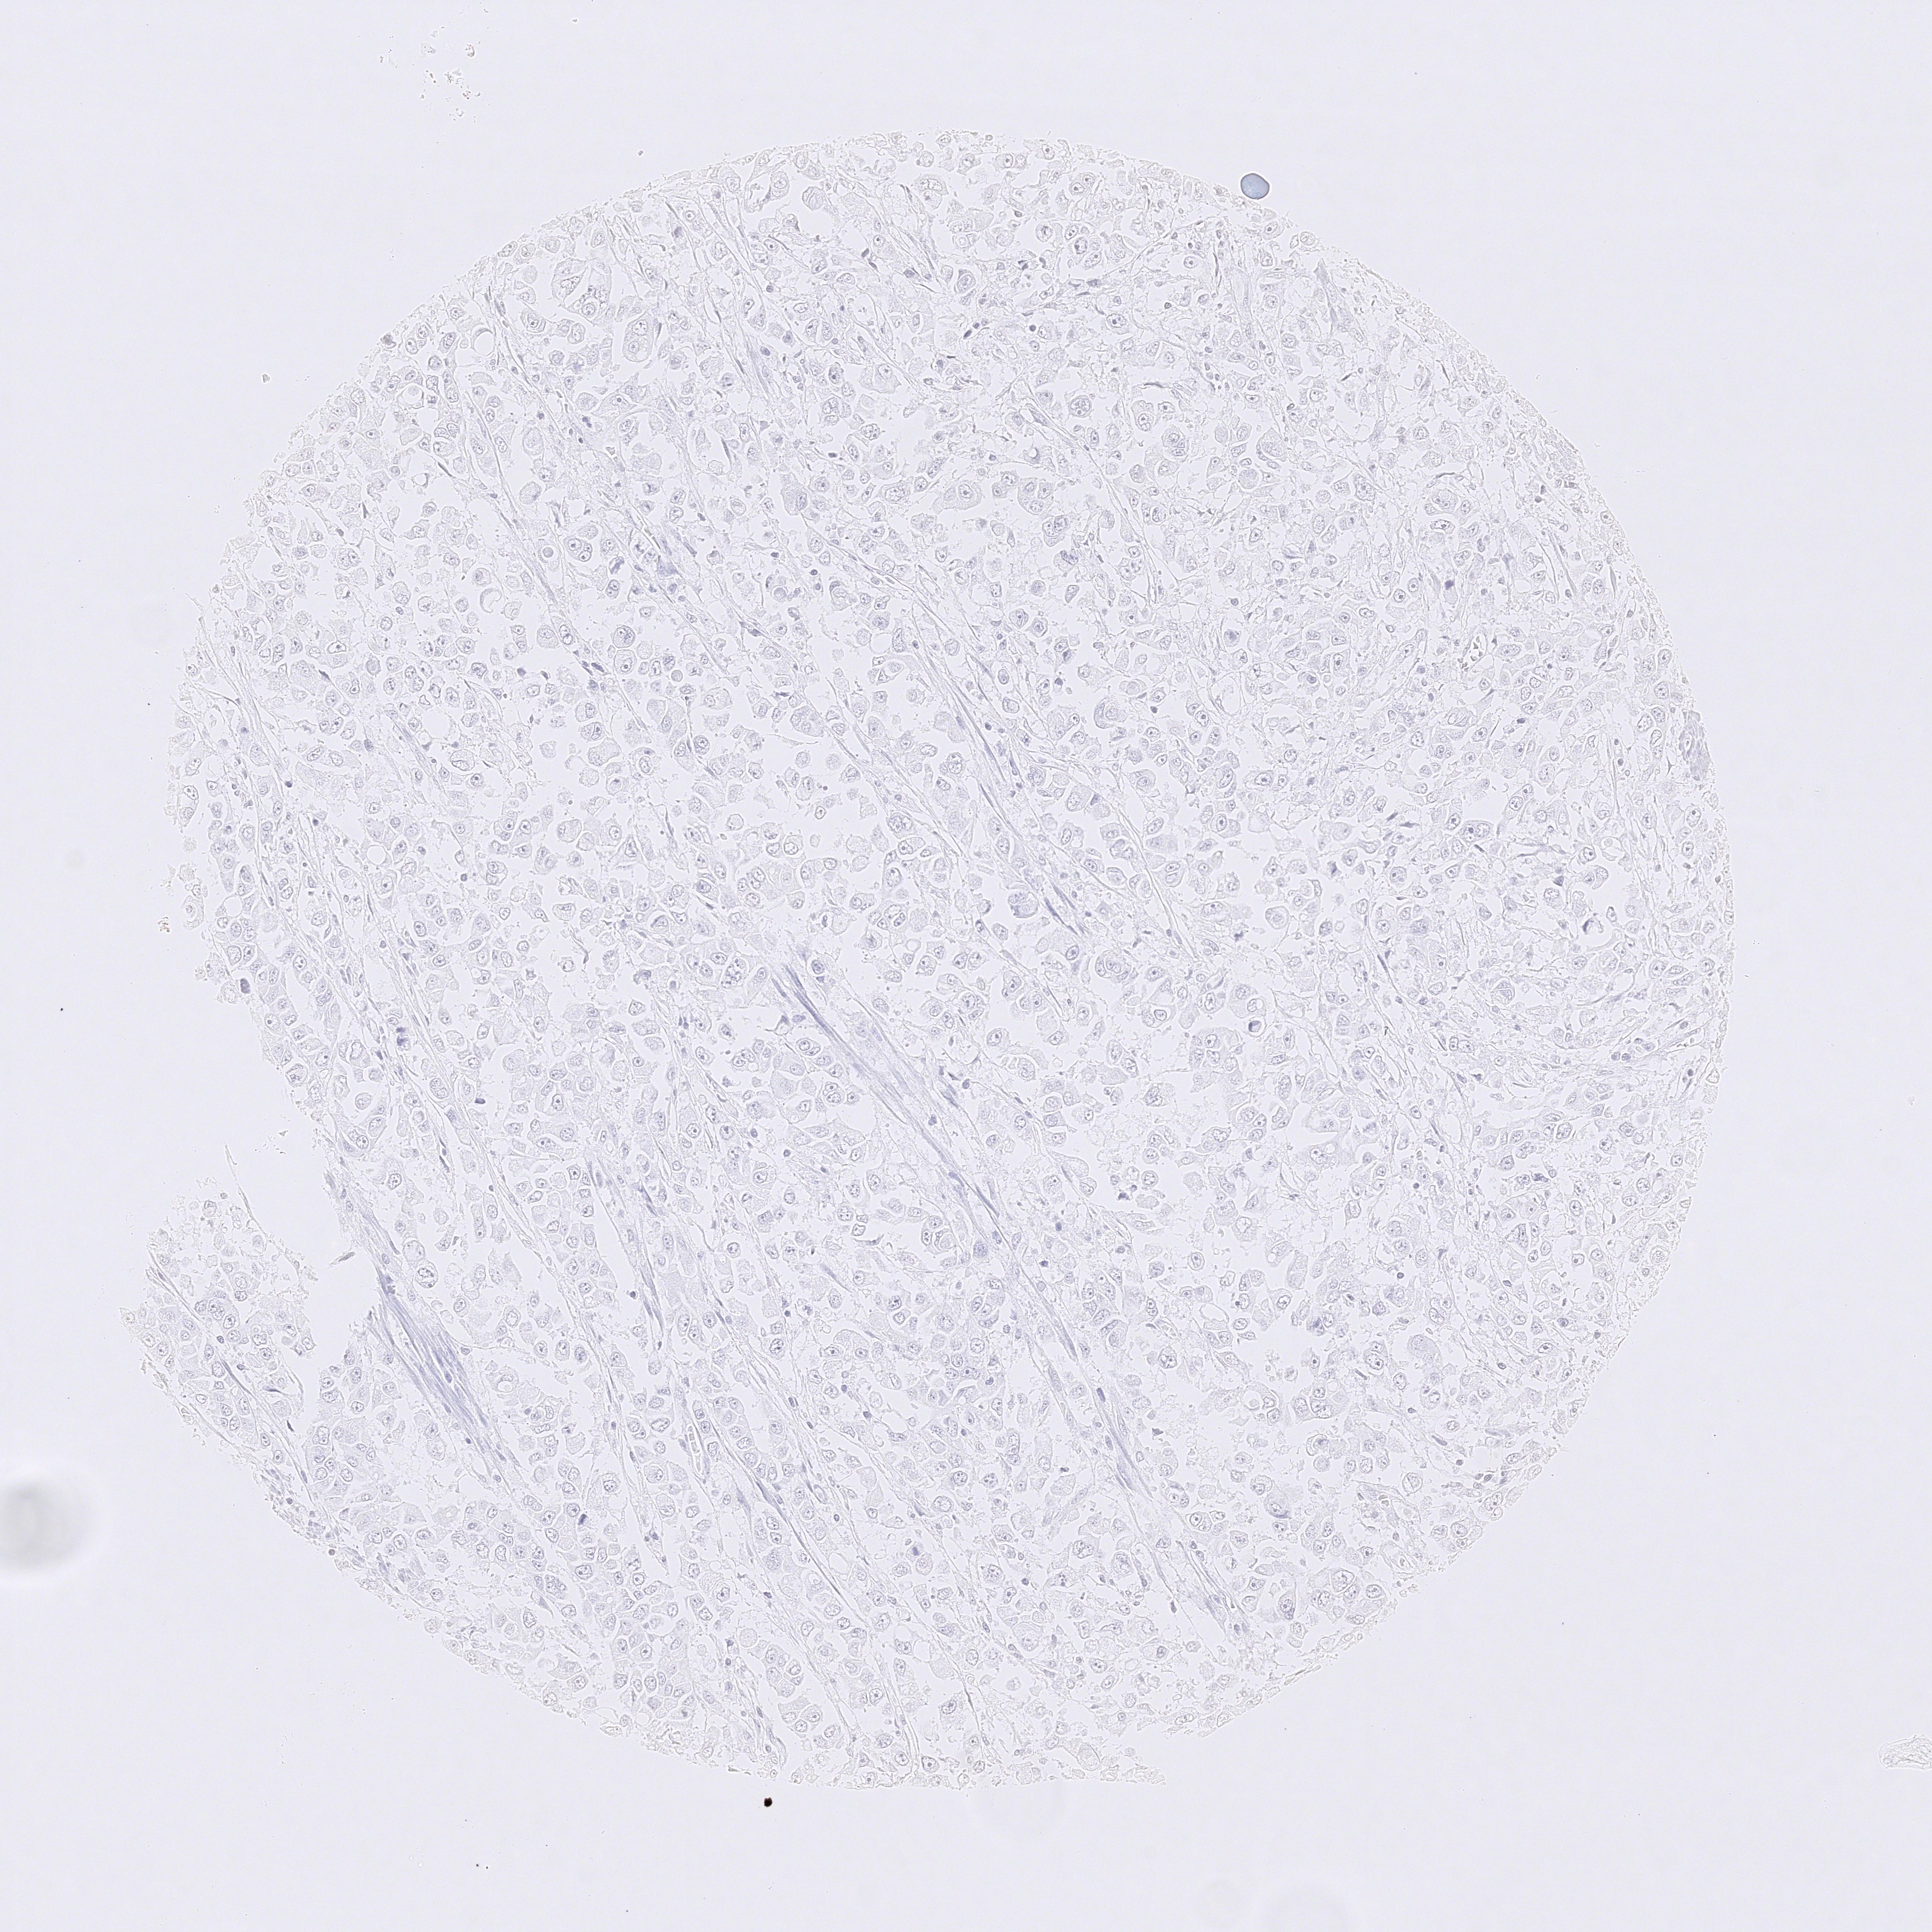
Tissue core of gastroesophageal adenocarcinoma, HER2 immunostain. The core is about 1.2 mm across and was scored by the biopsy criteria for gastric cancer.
Score 0, which is negative.